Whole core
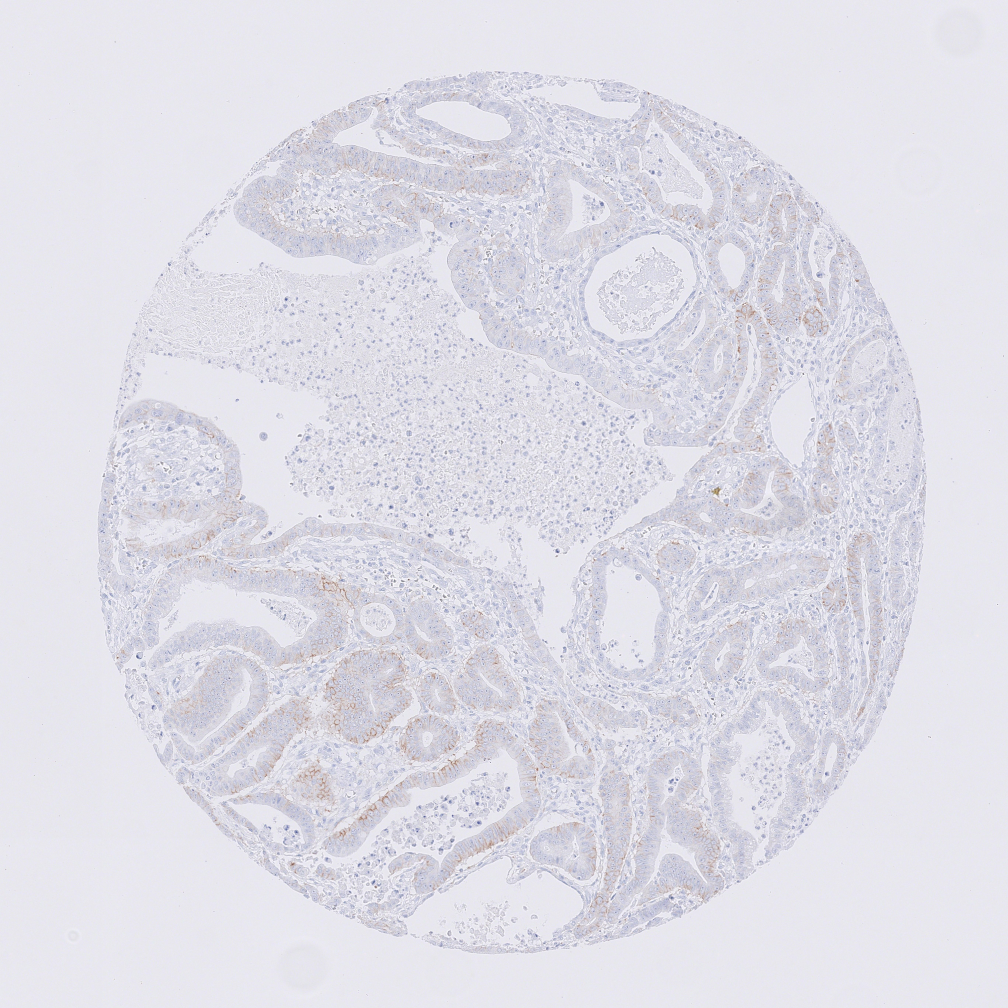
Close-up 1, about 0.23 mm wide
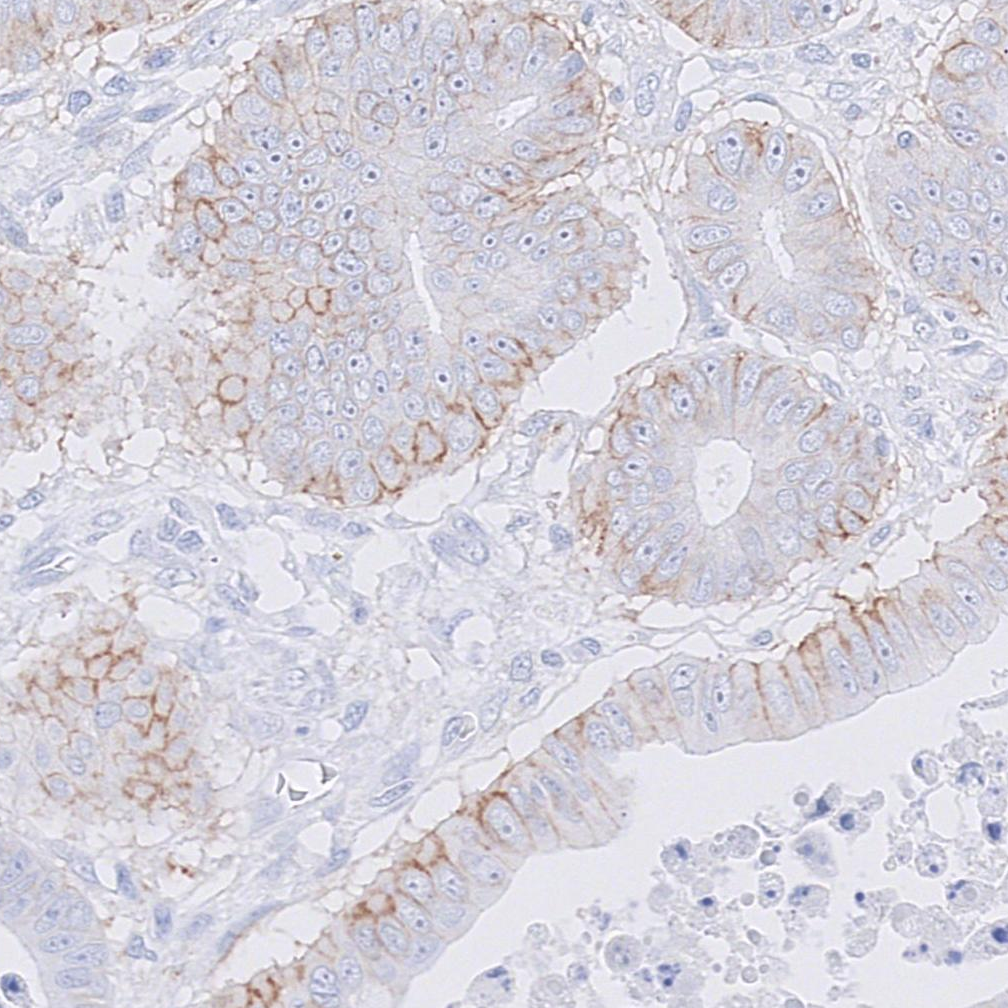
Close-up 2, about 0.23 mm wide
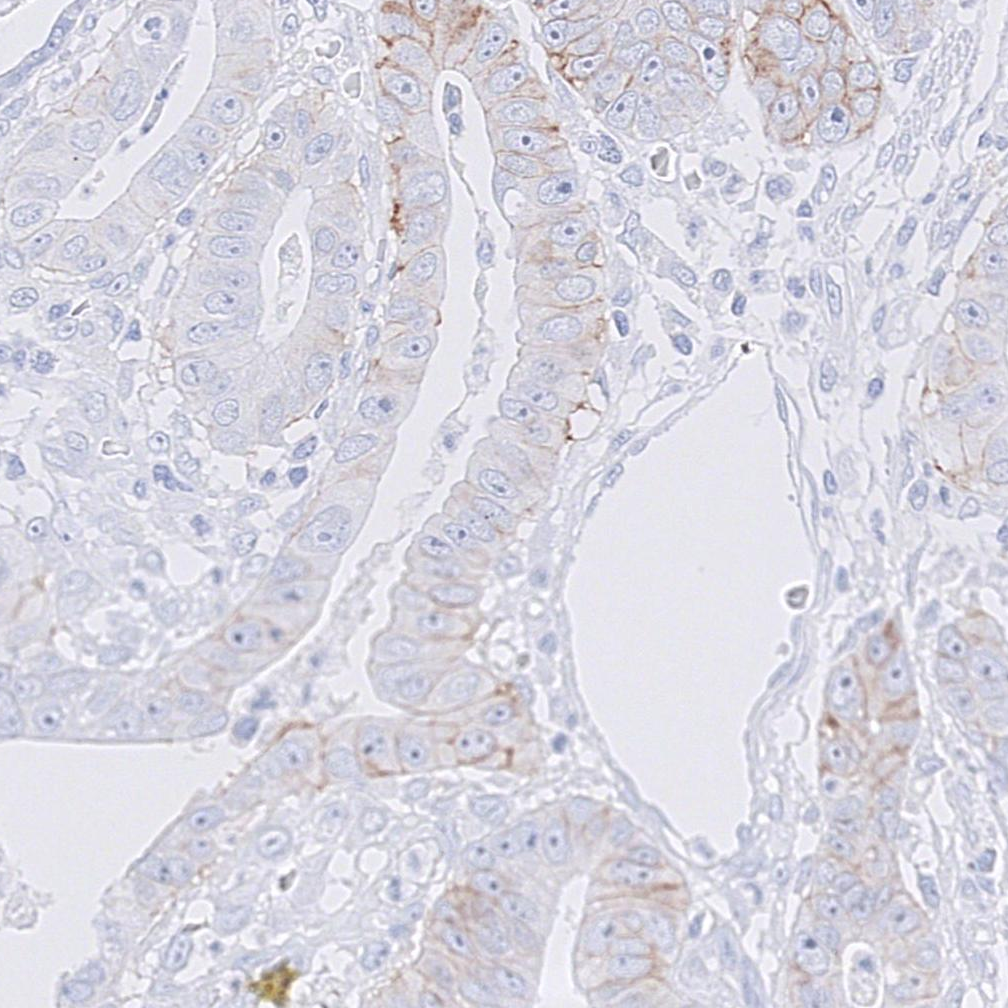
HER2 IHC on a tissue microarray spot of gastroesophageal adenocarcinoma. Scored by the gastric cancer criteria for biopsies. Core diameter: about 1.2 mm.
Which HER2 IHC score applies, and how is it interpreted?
Score 2+, which is equivocal.
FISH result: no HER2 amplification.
The final HER2 status is negative.